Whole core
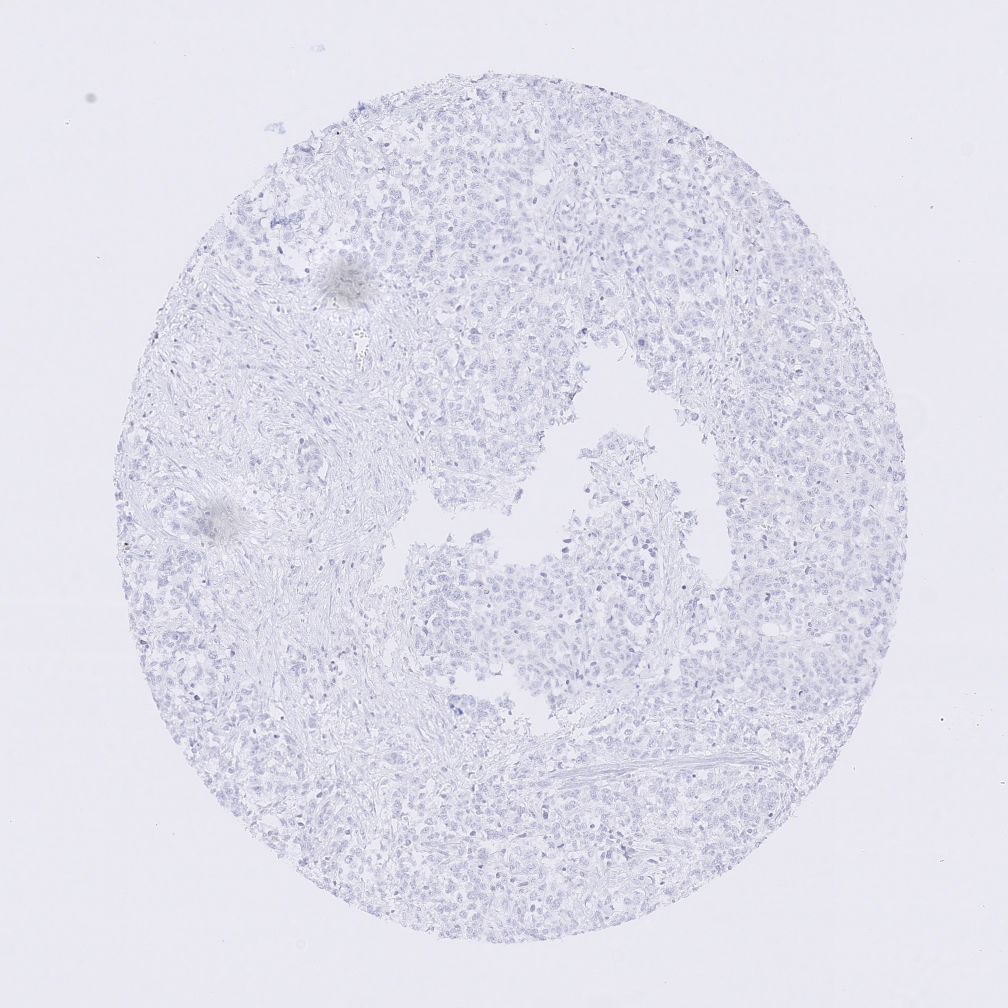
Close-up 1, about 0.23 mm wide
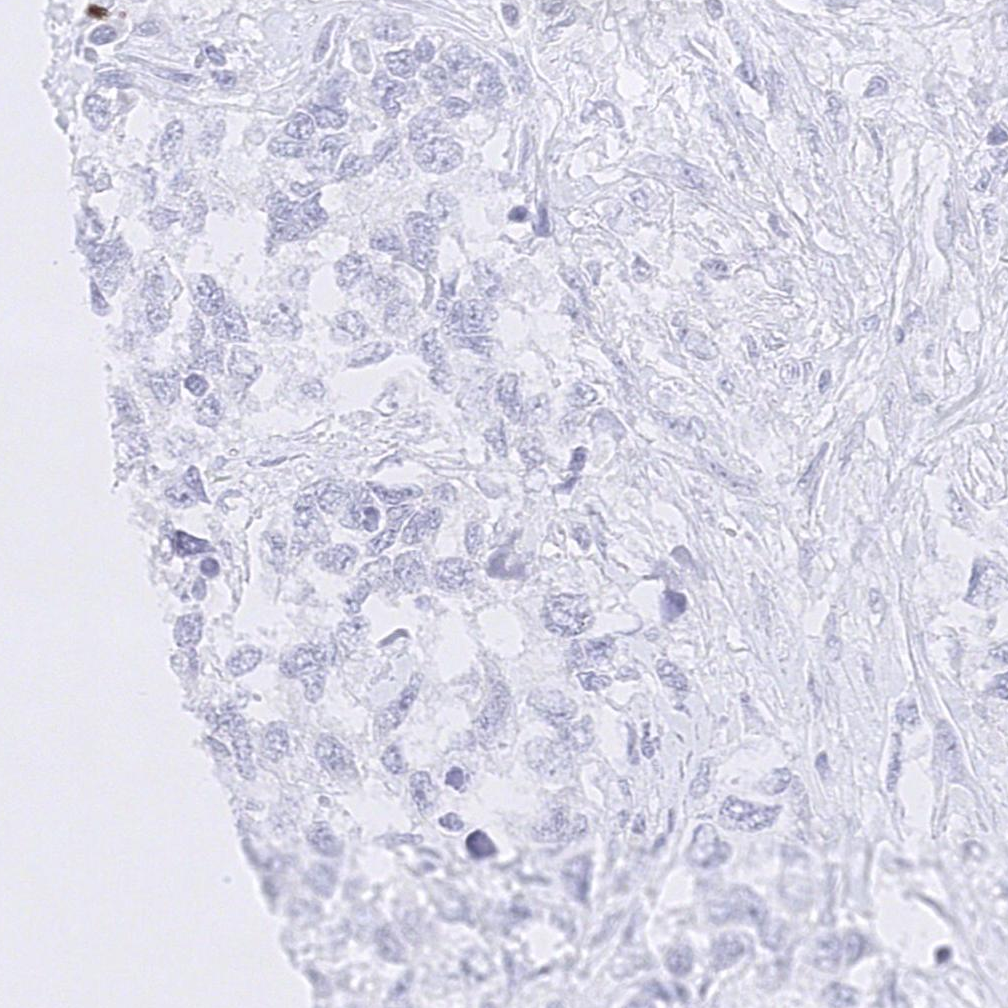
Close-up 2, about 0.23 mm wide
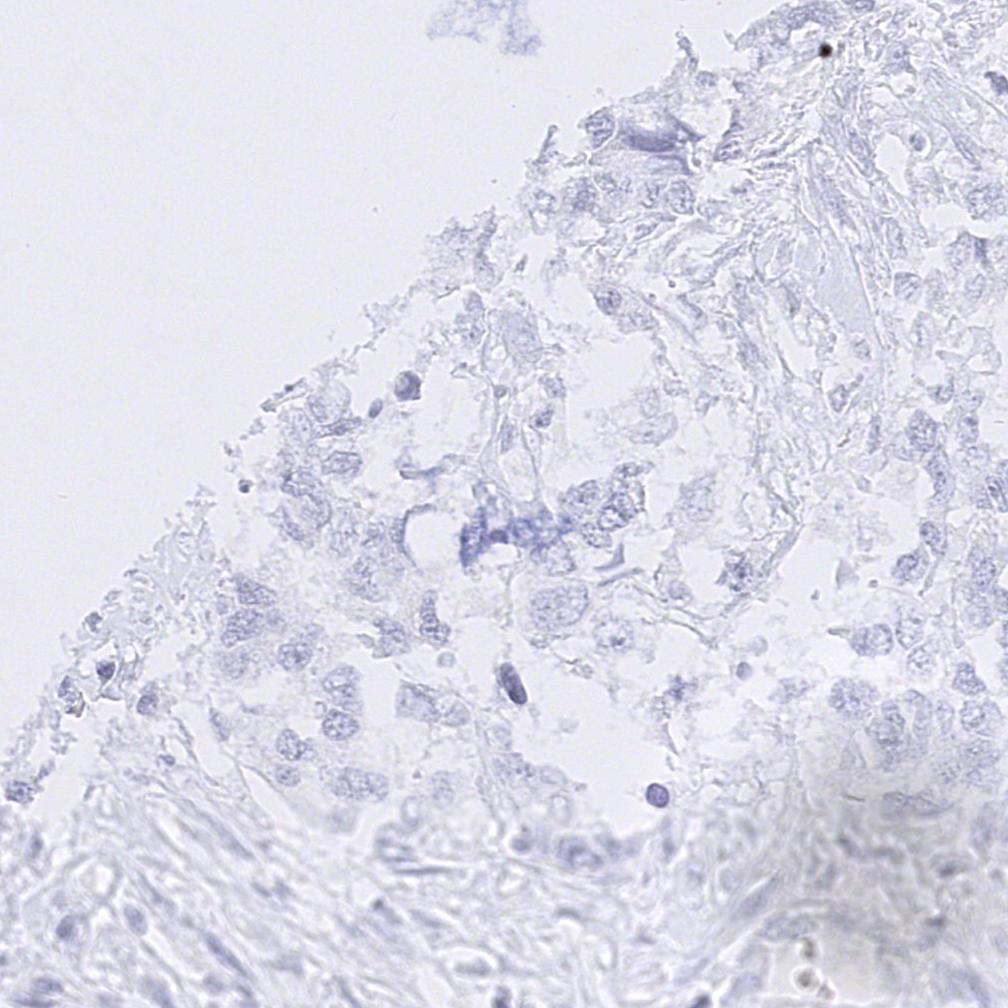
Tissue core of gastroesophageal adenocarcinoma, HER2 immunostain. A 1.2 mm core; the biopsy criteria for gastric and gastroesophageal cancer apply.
{"her2_score": "0", "interpretation": "negative"}